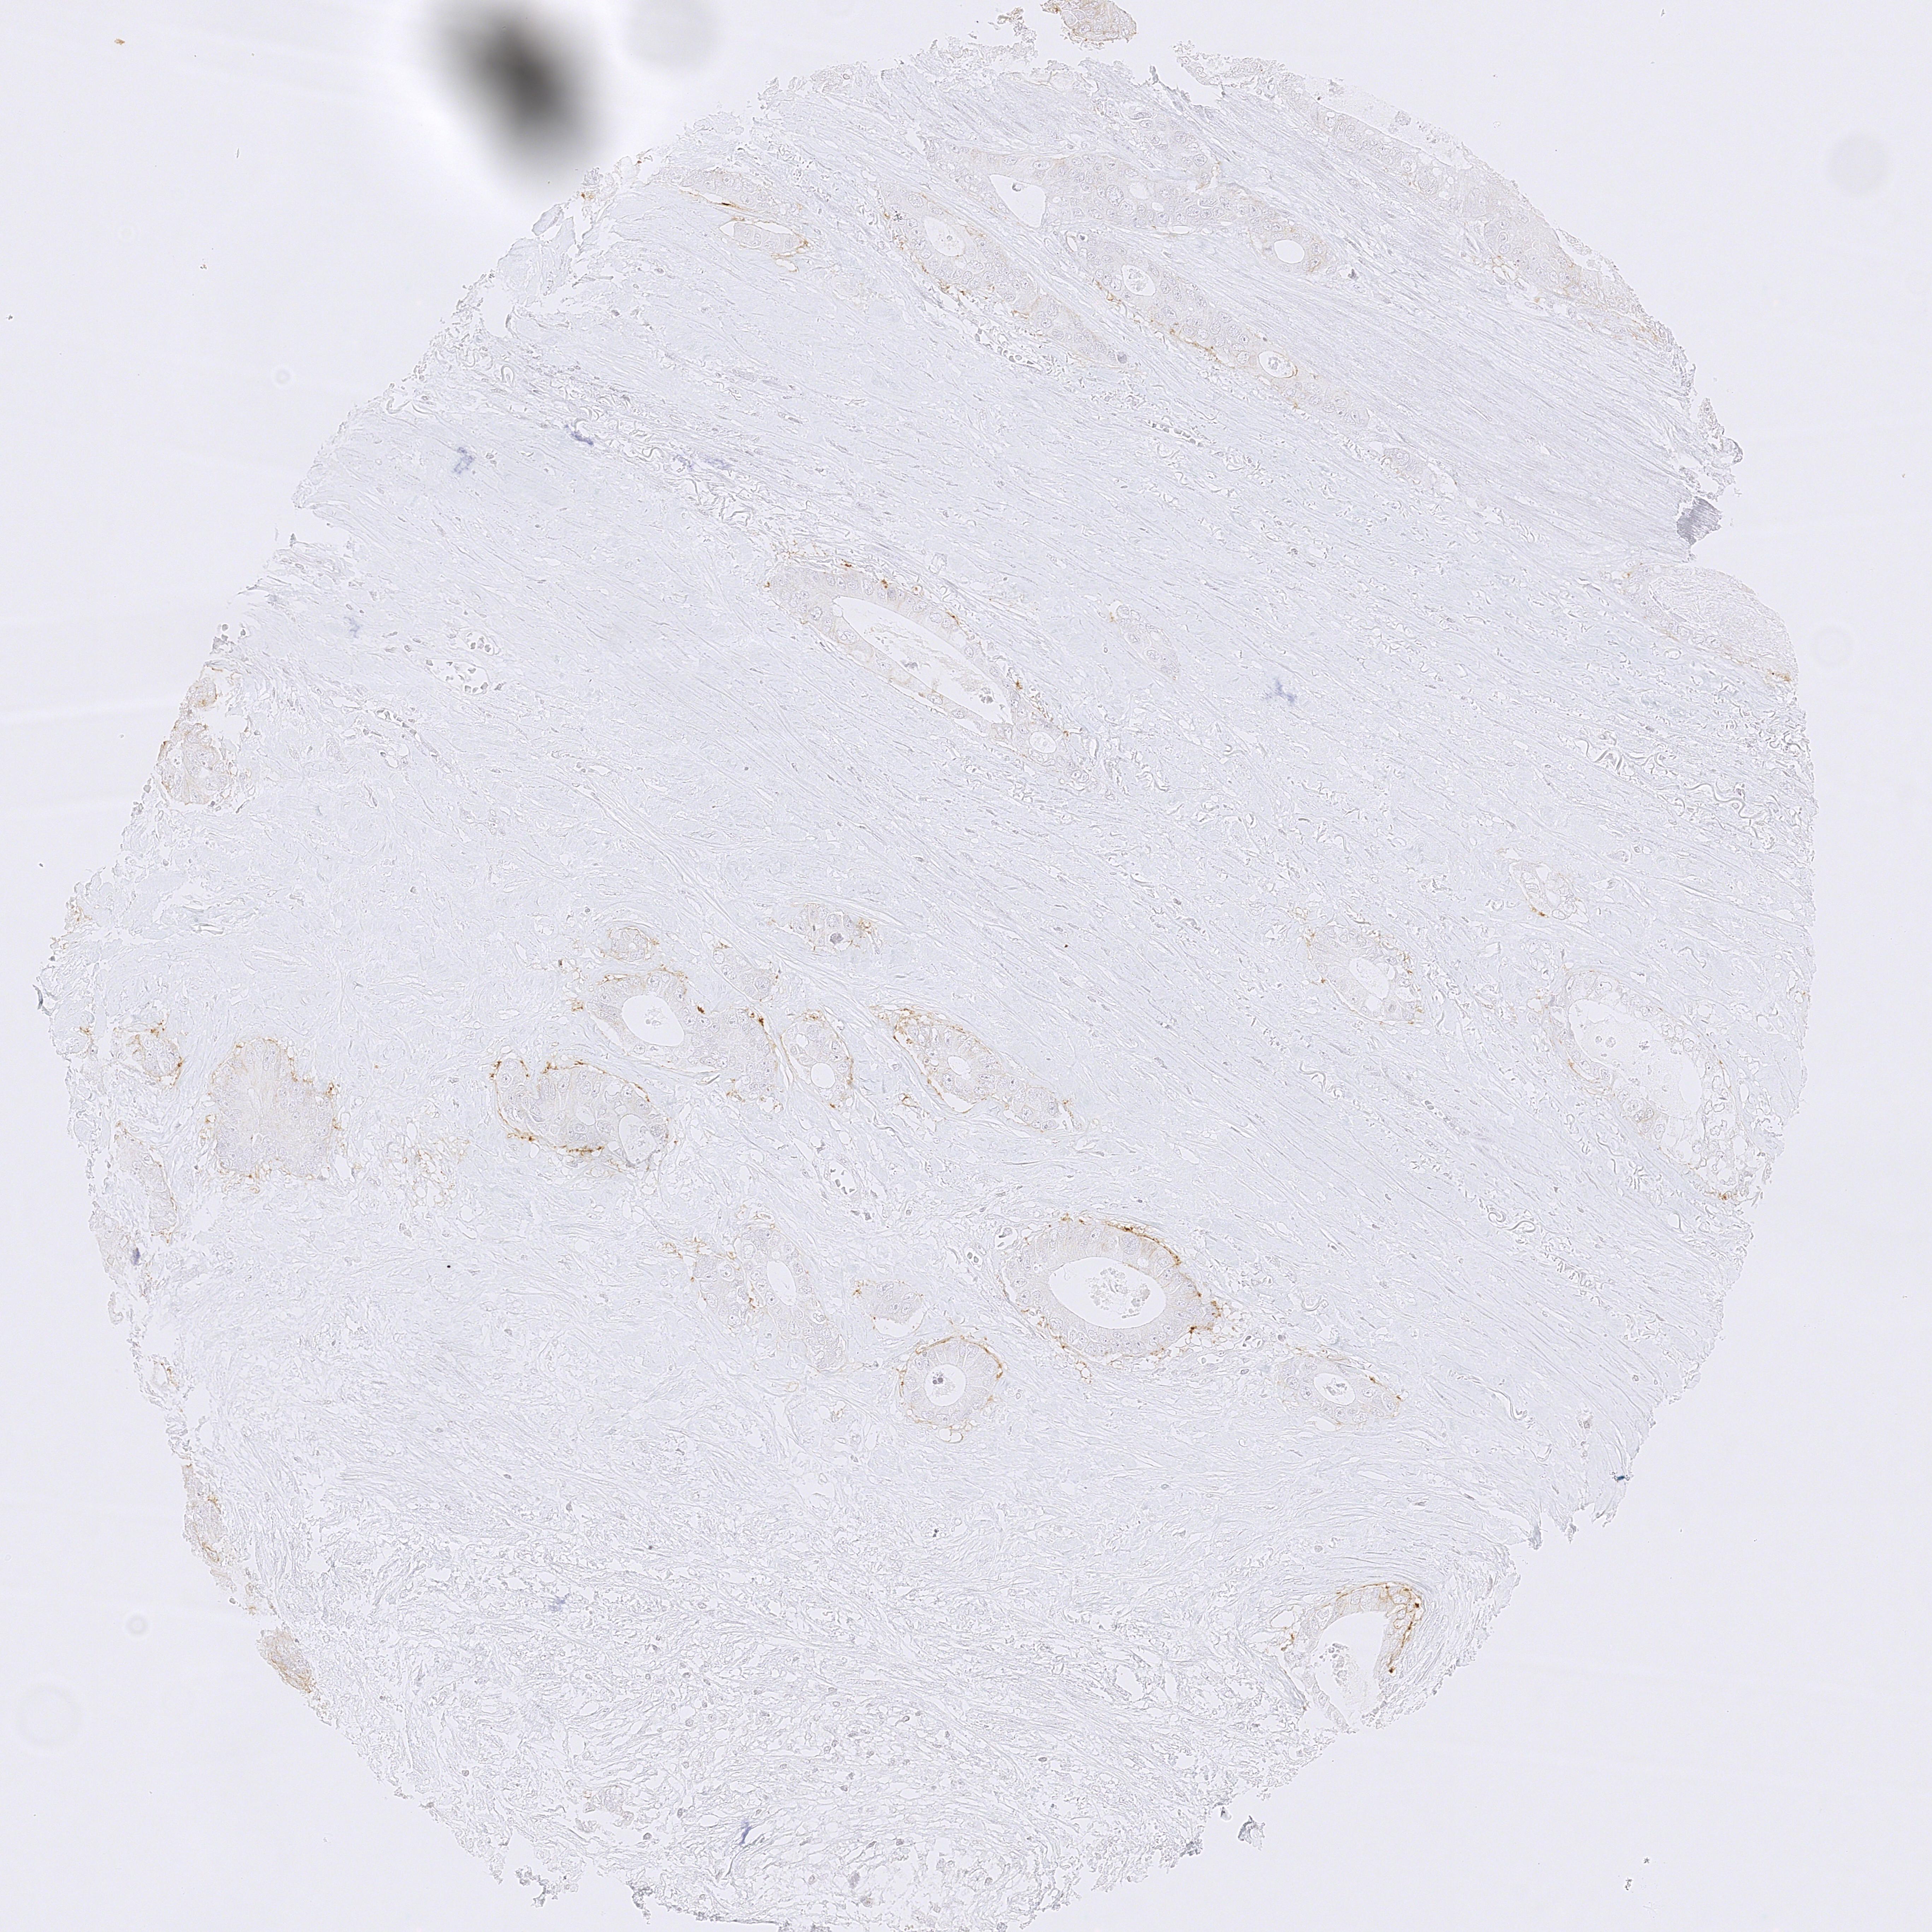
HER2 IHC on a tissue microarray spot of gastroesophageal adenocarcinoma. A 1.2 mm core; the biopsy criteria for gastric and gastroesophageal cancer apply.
IHC score 1+, defined as very weak membrane staining in a group of at least 5 tumor cells. The result is negative.